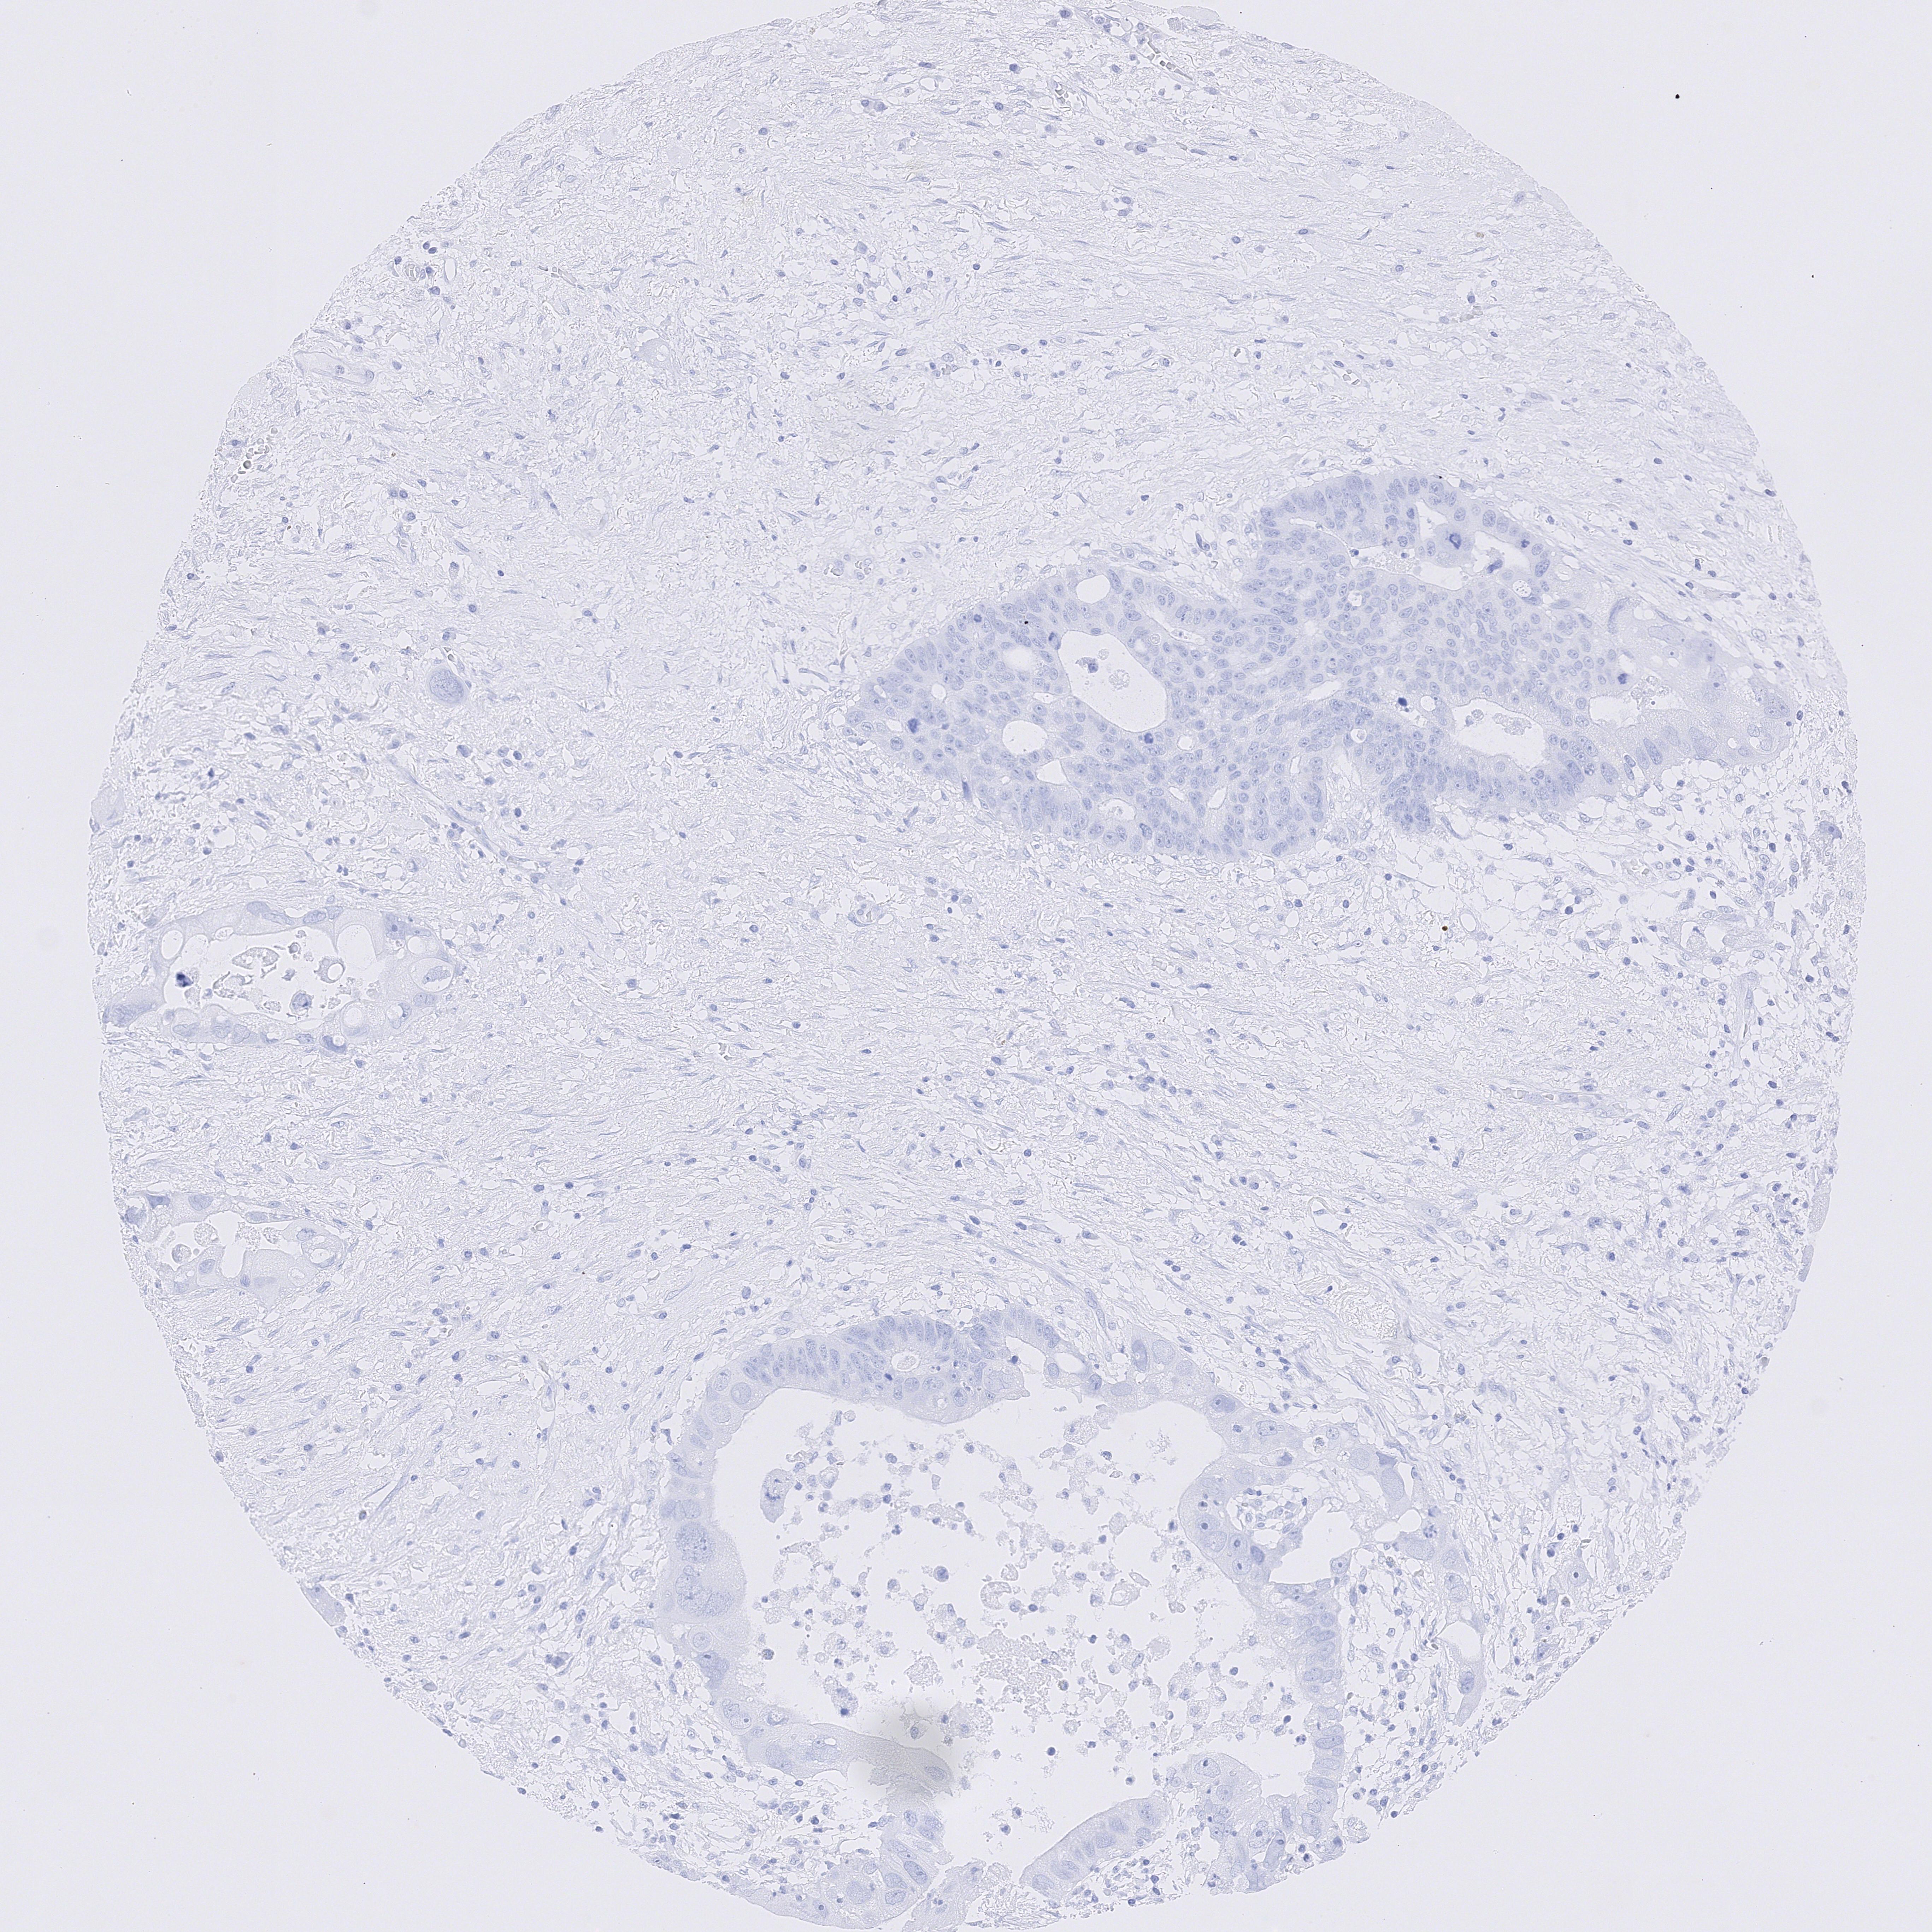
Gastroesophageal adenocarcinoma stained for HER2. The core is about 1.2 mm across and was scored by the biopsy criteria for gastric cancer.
HER2 IHC score: 0
Interpretation: negative